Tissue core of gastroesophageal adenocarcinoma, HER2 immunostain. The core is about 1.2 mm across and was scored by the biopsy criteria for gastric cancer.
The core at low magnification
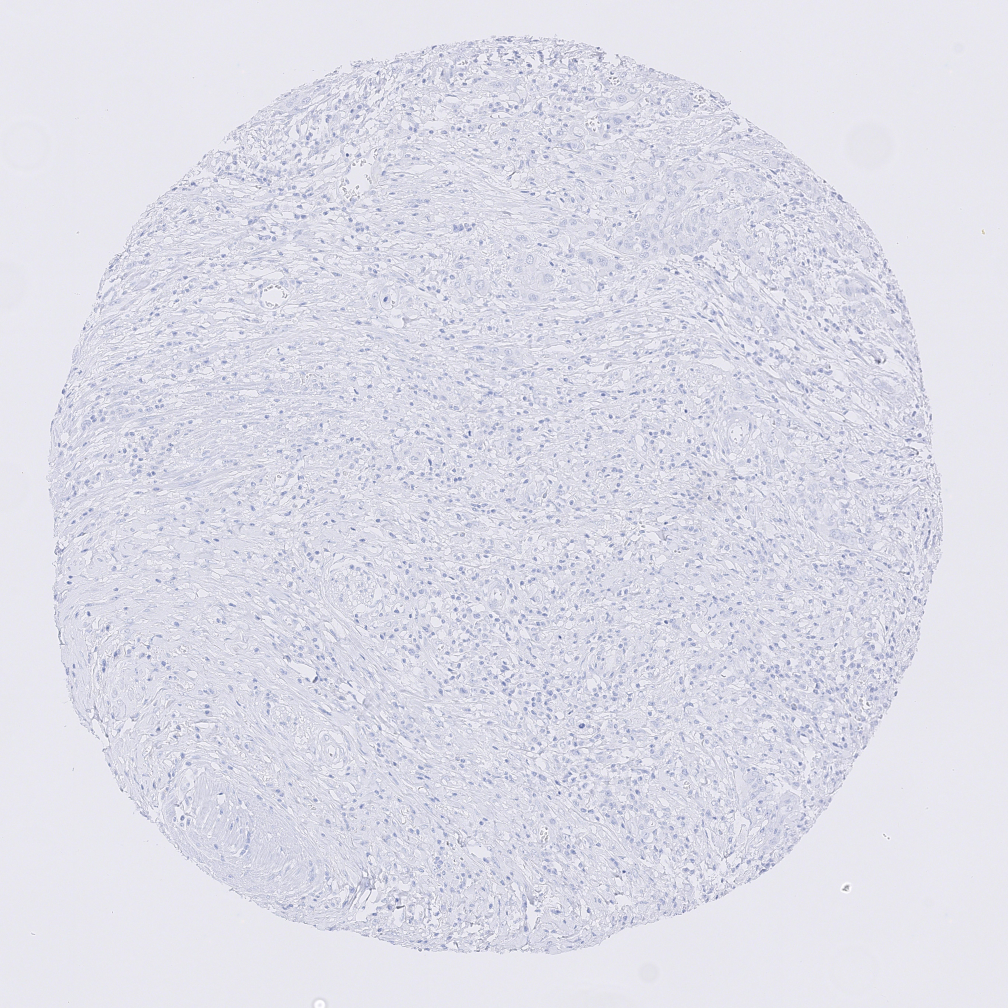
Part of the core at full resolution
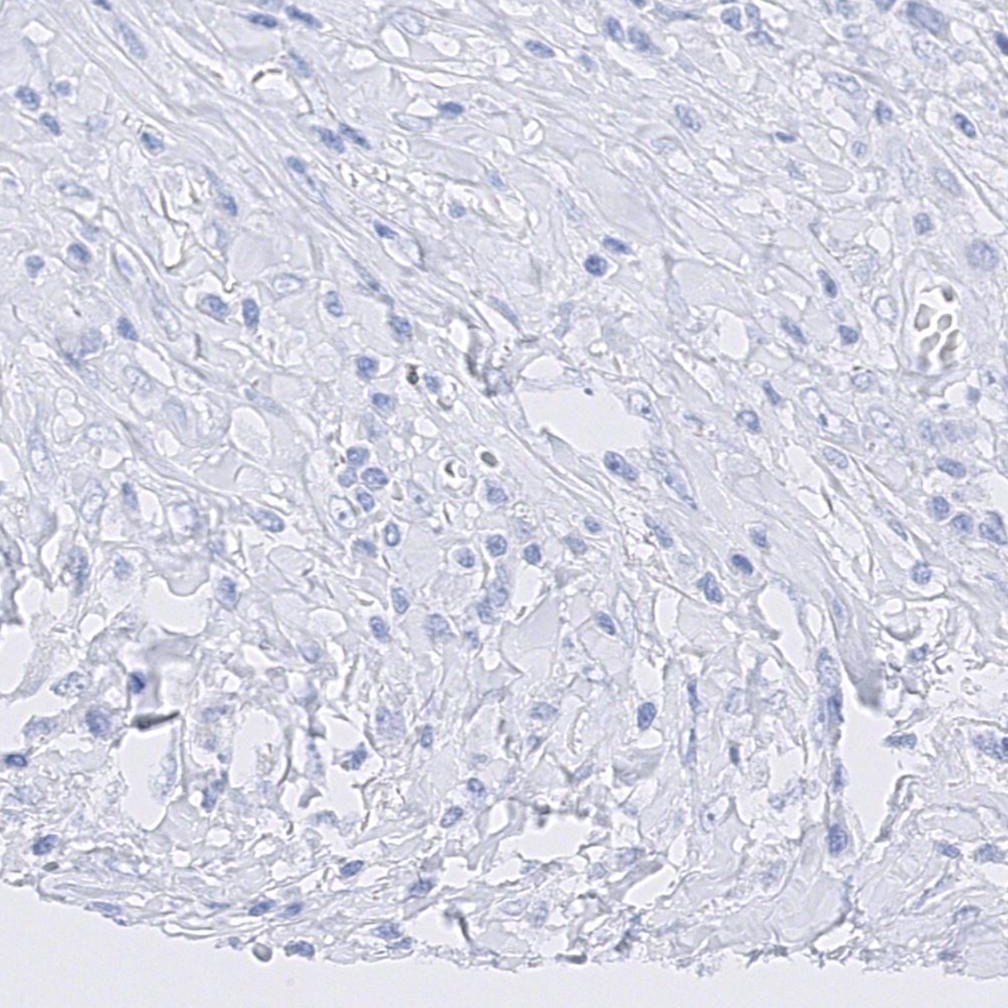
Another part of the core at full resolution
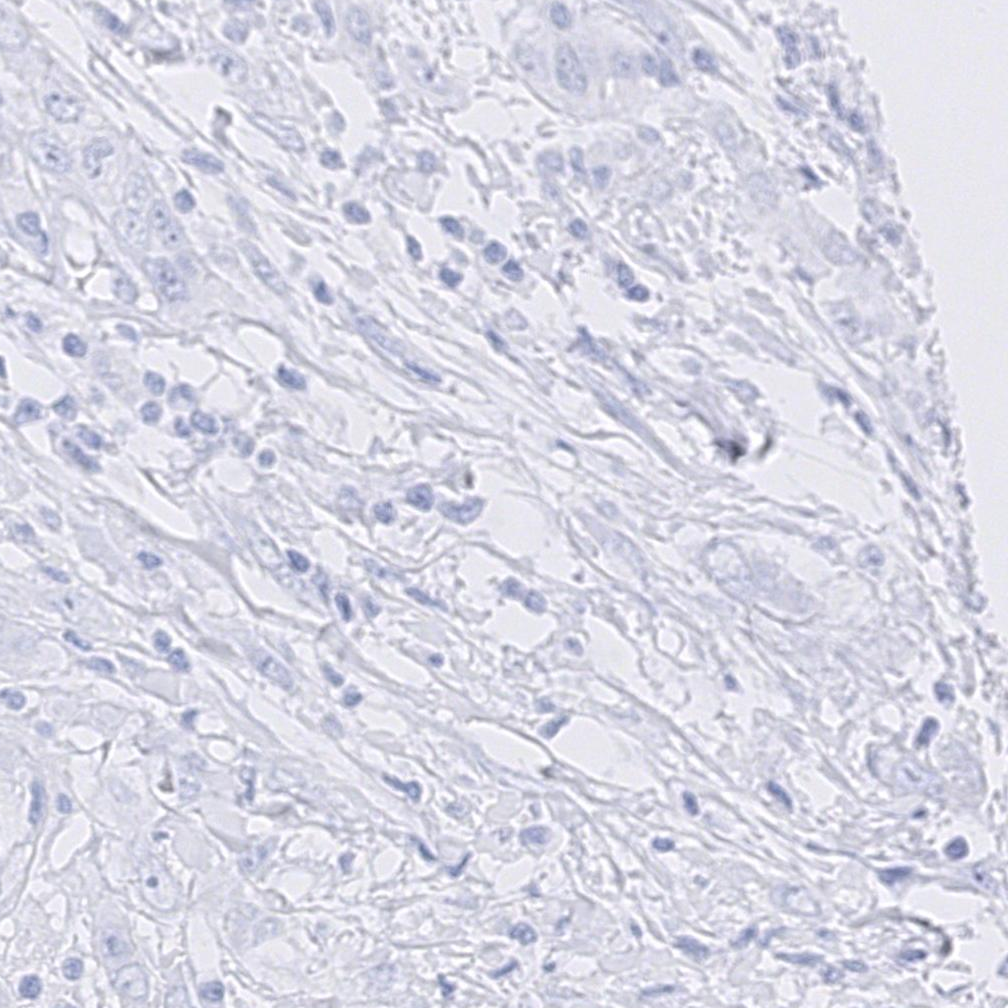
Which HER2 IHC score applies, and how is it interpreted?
HER2 IHC score: 0 (negative).